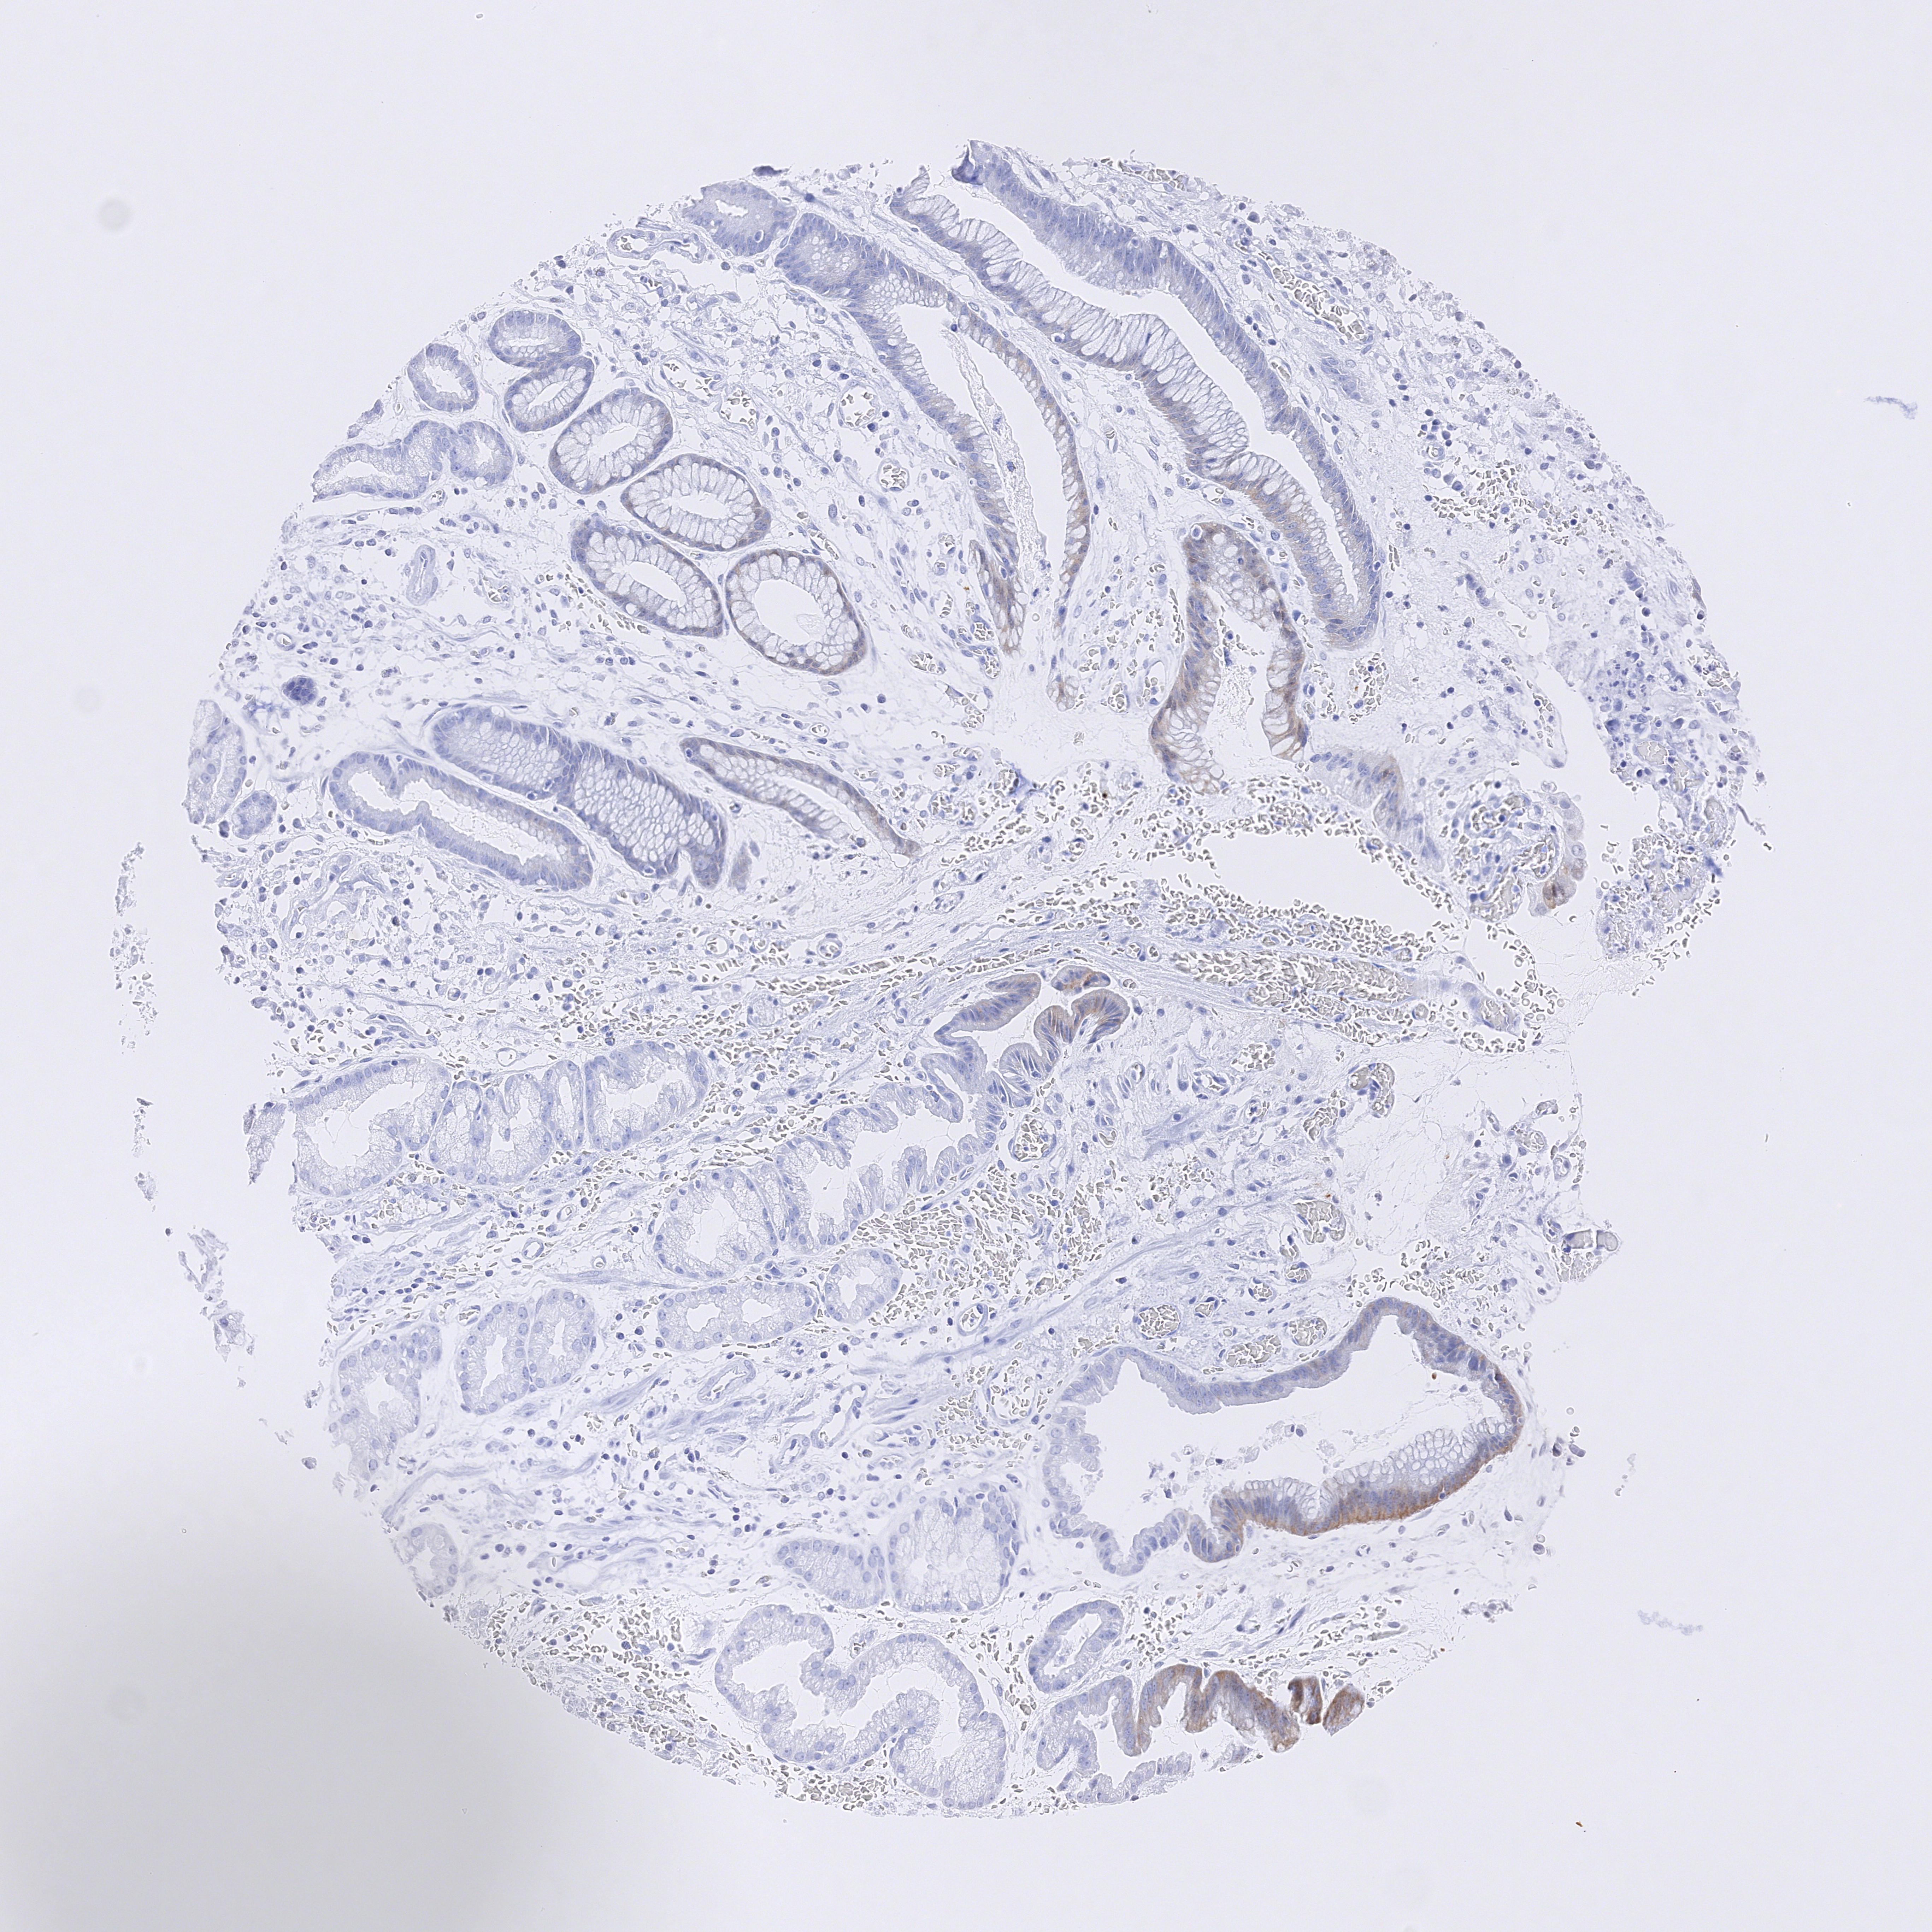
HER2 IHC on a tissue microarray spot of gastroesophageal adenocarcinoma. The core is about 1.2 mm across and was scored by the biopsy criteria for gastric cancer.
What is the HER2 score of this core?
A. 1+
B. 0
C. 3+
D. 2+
B. 0